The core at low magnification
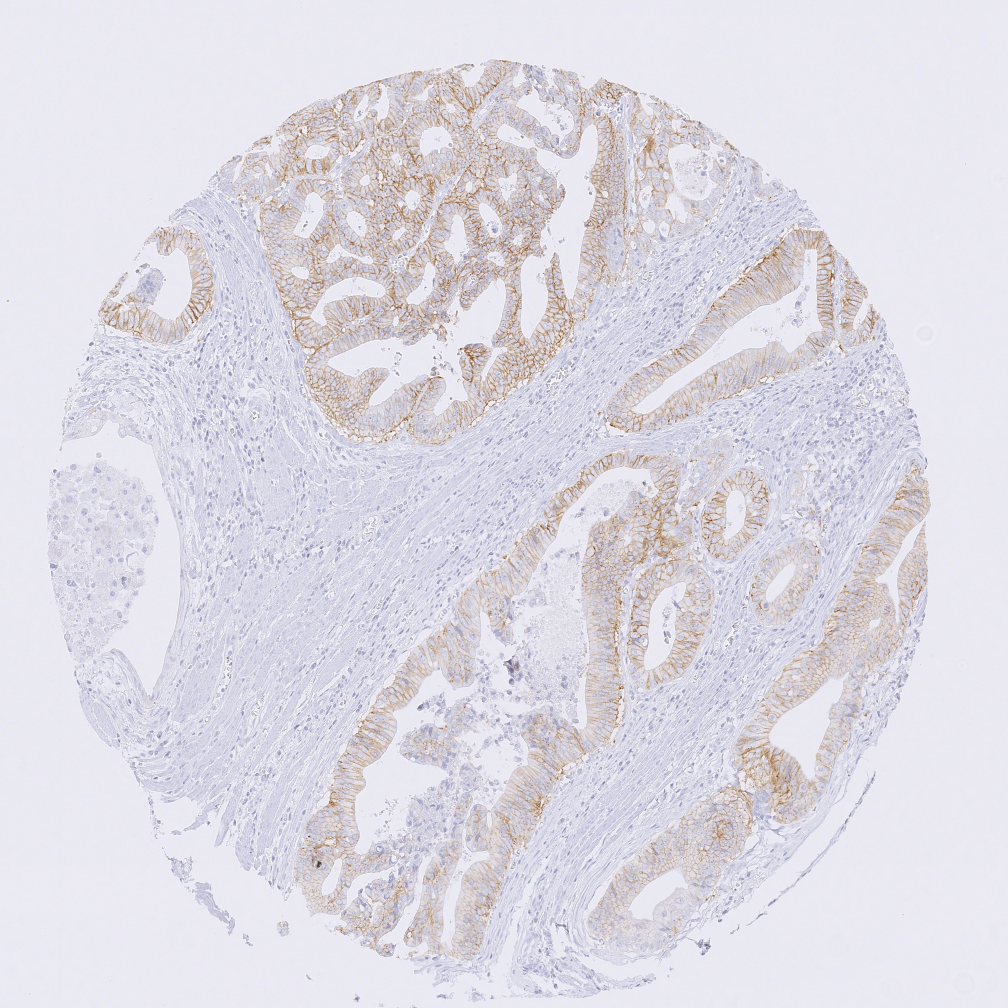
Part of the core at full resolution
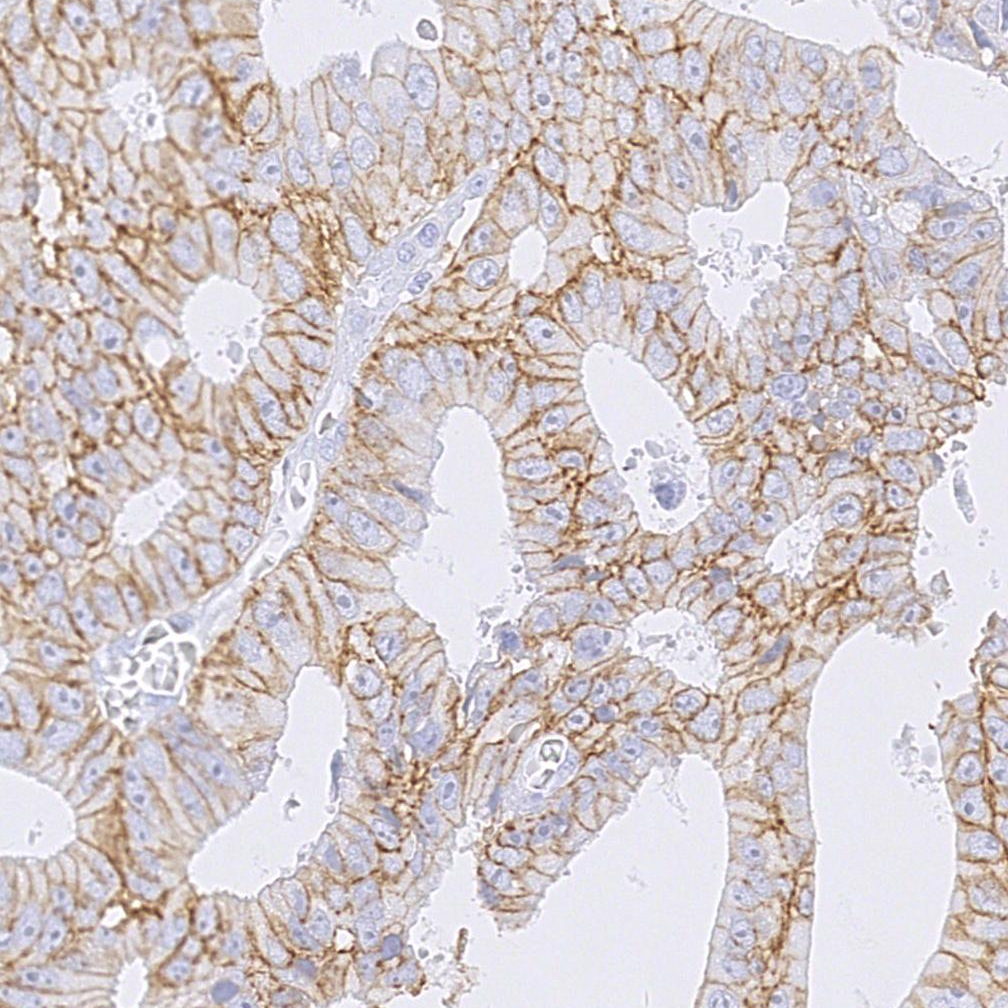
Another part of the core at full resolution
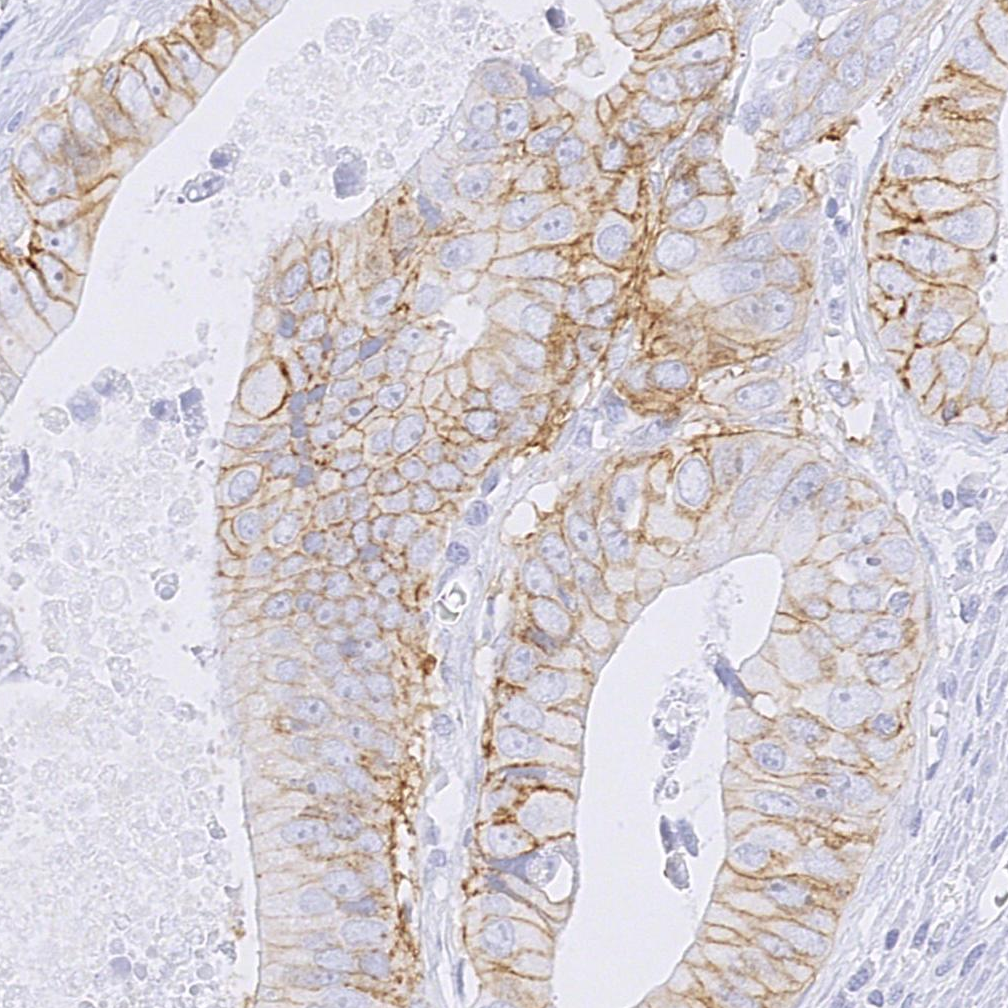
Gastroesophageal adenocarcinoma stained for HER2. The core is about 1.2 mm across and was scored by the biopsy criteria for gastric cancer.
IHC score: 2+, equivocal. This score means a cluster of 5 or more tumor cells with weak to moderate membrane staining, complete, basolateral or lateral.
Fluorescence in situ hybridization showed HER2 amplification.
IHC 2+ with this result gives a final HER2 status of positive.